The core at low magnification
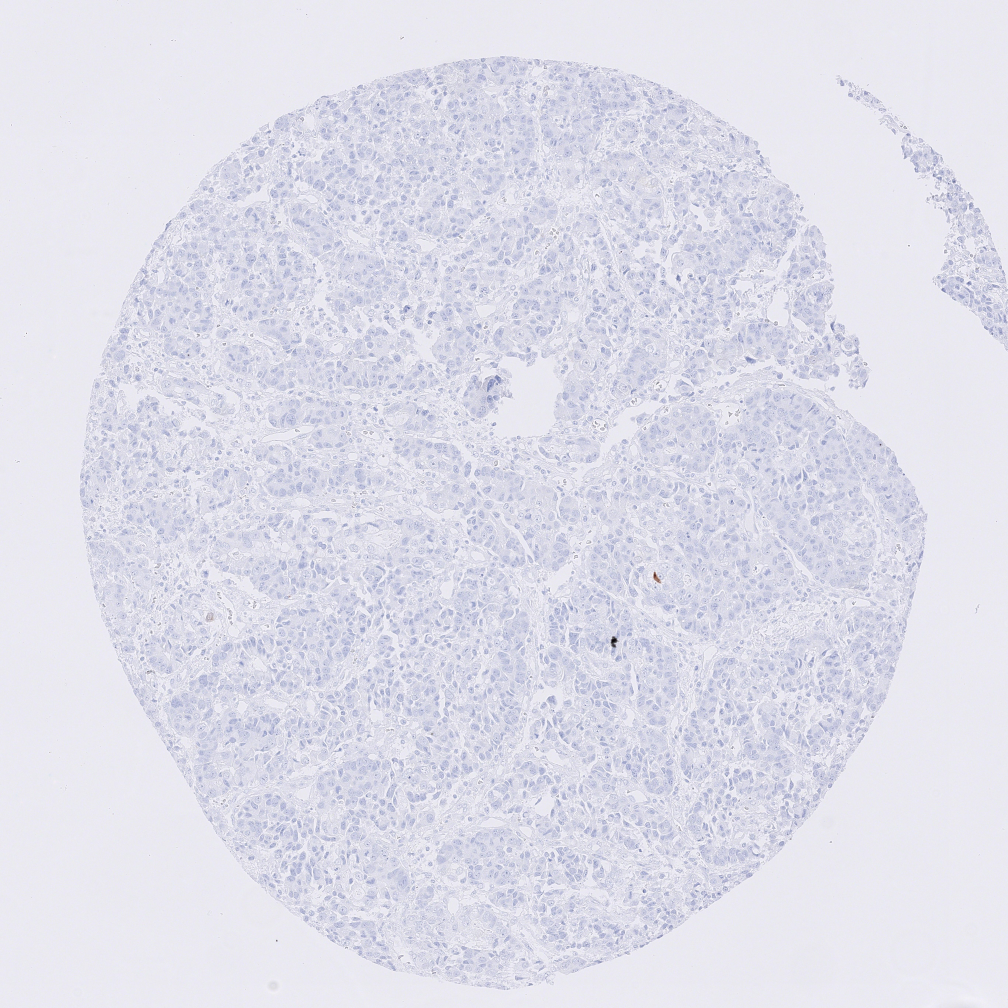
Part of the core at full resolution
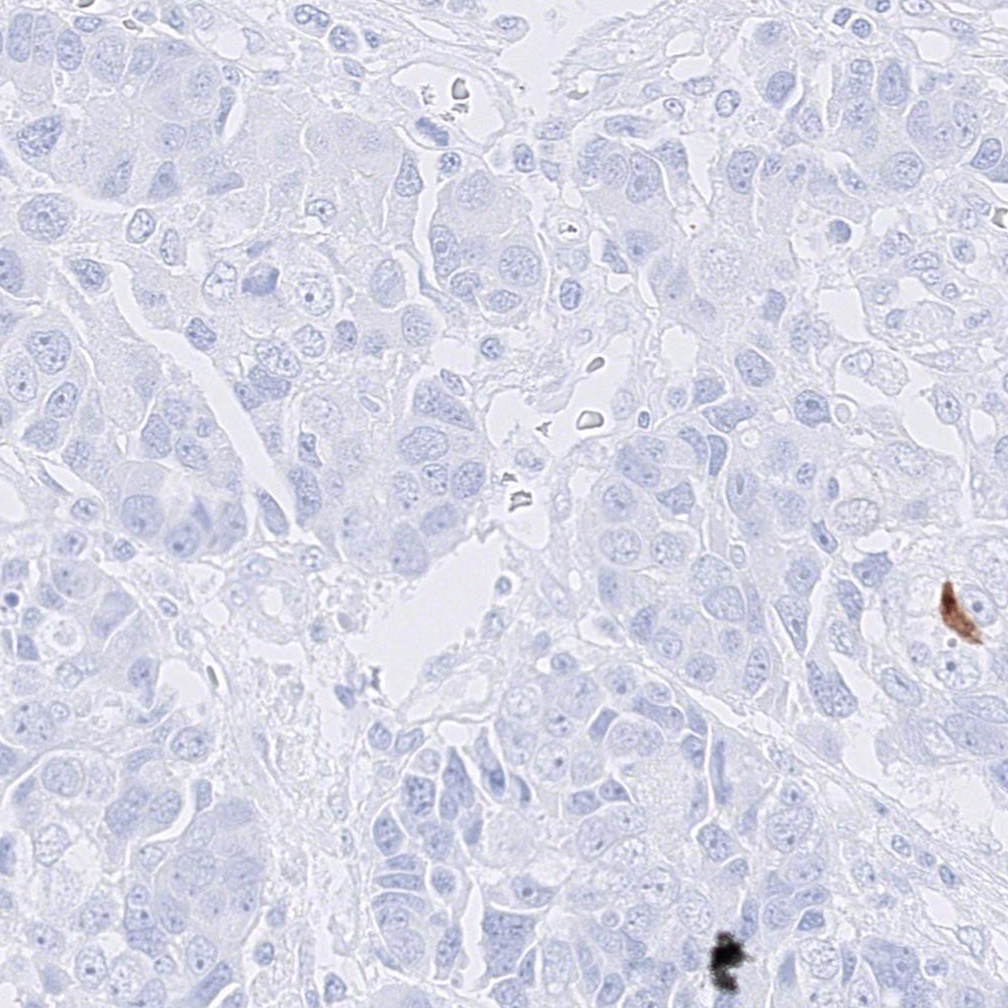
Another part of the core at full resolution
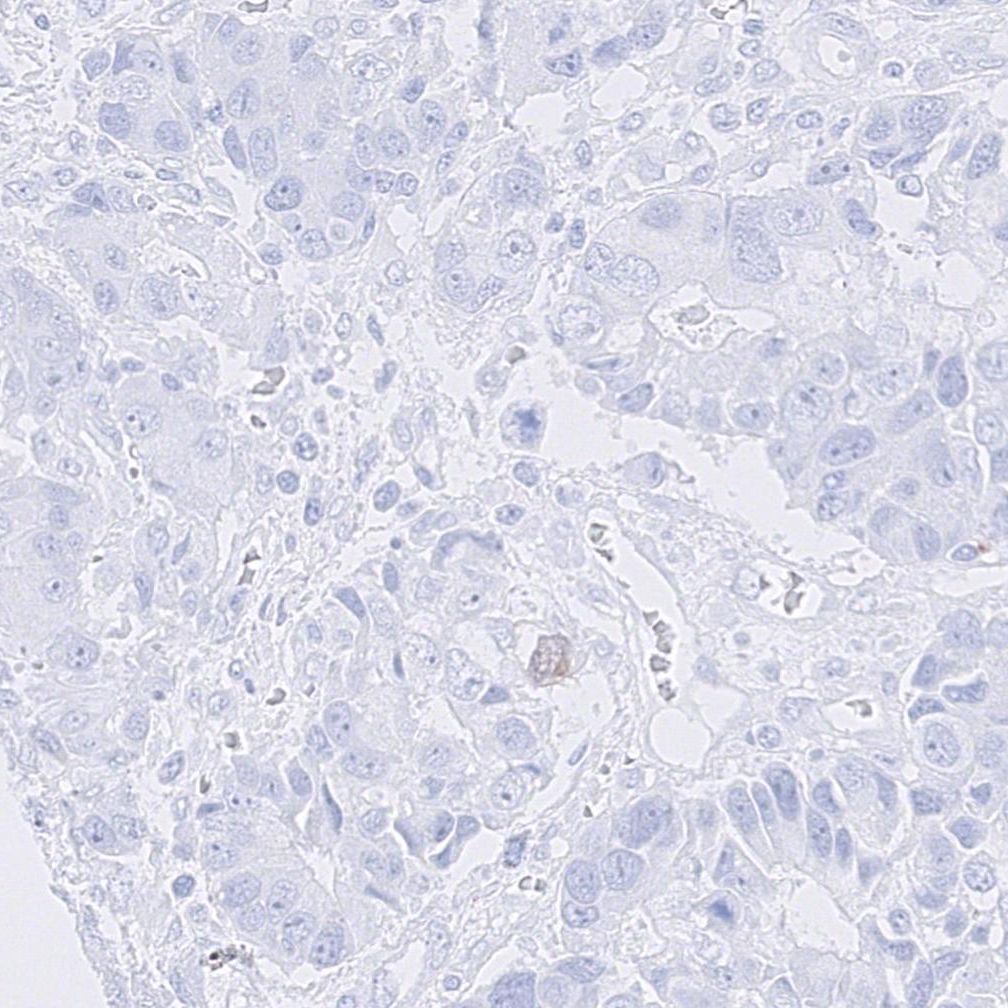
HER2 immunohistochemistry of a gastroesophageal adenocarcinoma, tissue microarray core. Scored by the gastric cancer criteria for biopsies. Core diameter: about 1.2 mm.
Score 0, which is negative.